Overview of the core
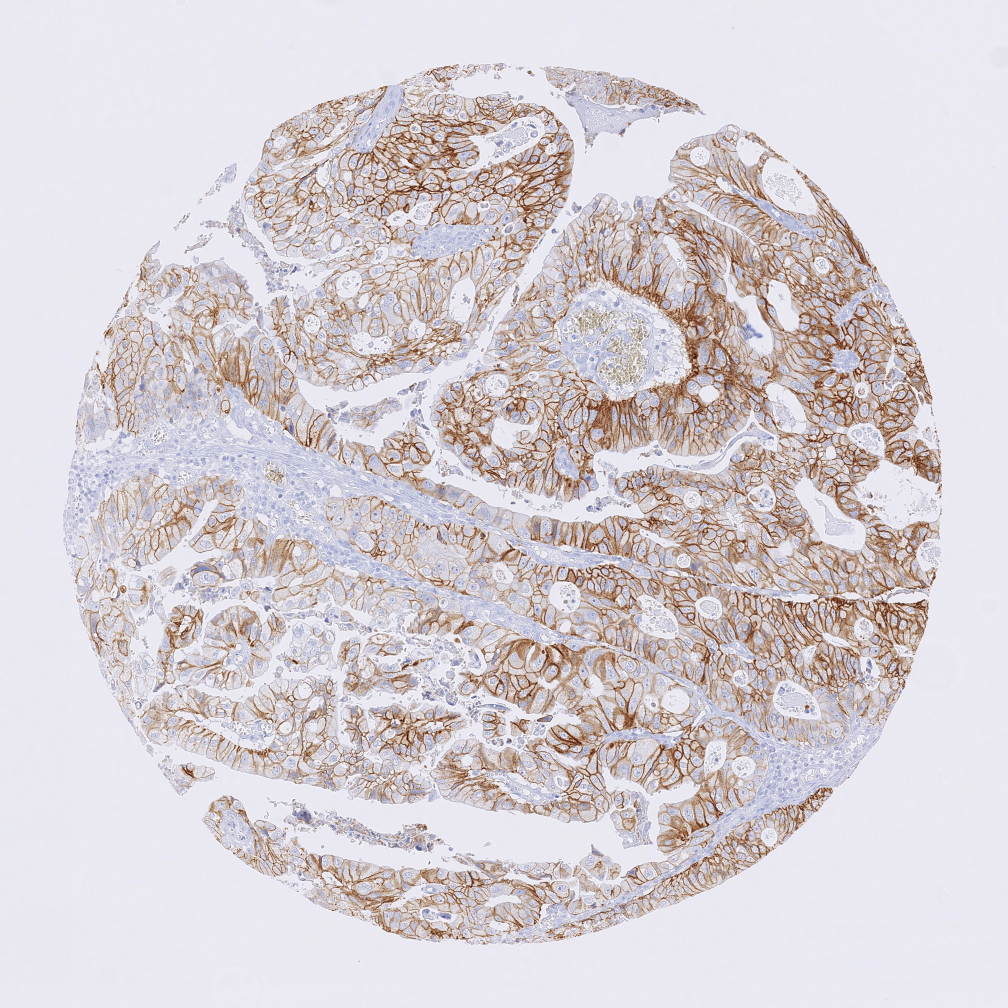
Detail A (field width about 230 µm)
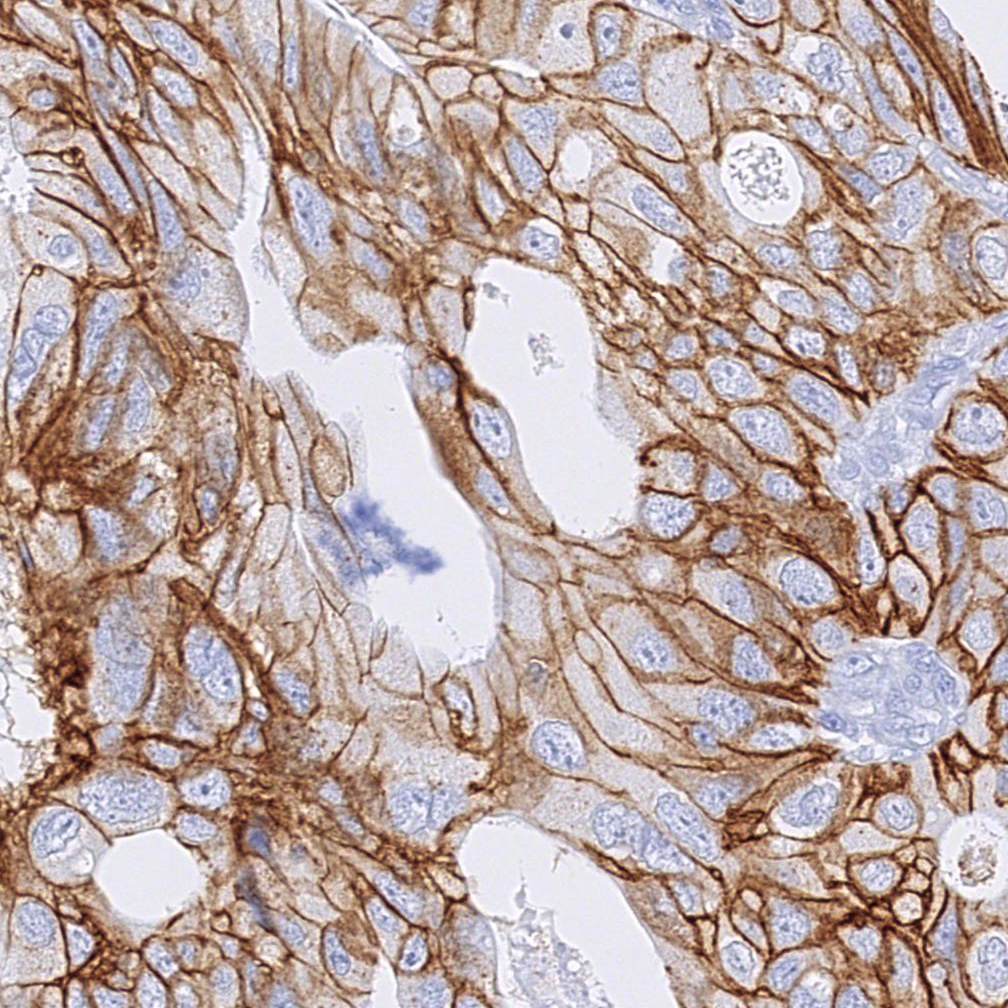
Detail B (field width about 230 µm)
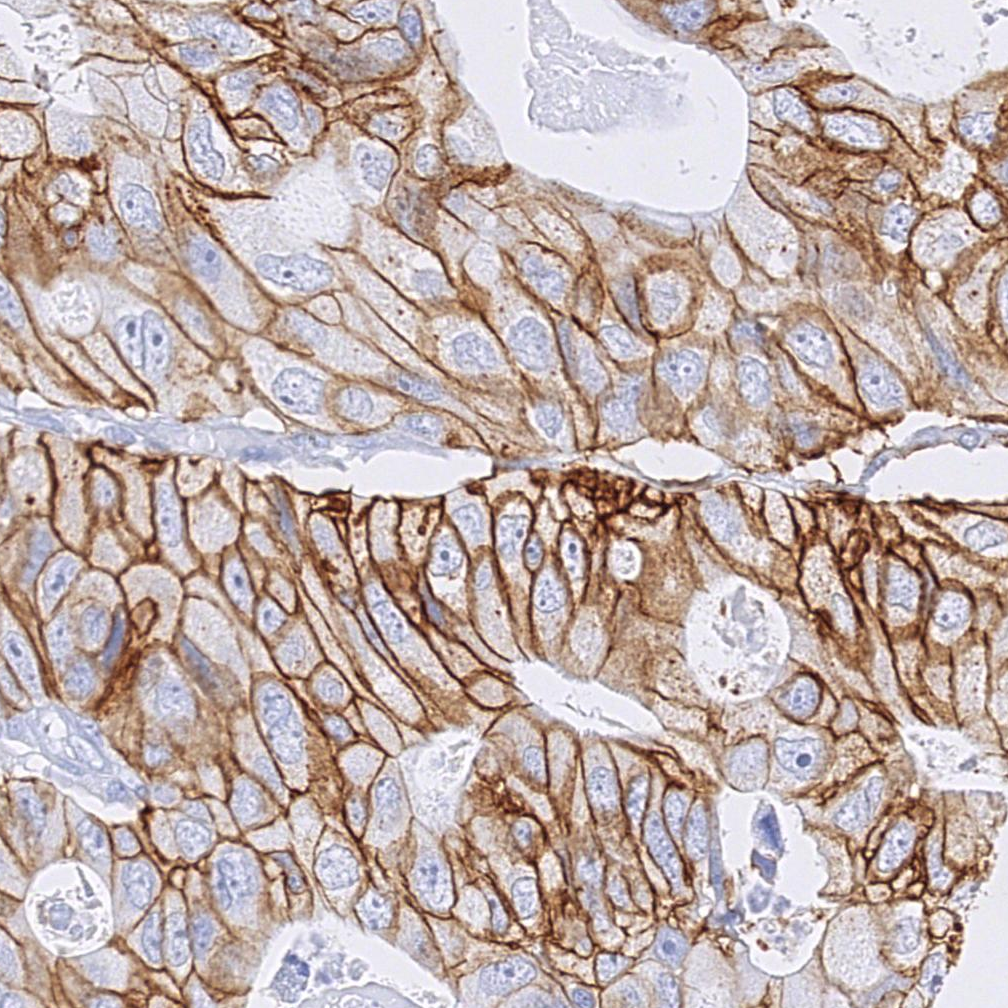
Gastroesophageal adenocarcinoma stained for HER2.
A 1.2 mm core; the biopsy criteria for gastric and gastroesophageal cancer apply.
{"her2_ihc_score": "3+", "interpretation": "positive"}